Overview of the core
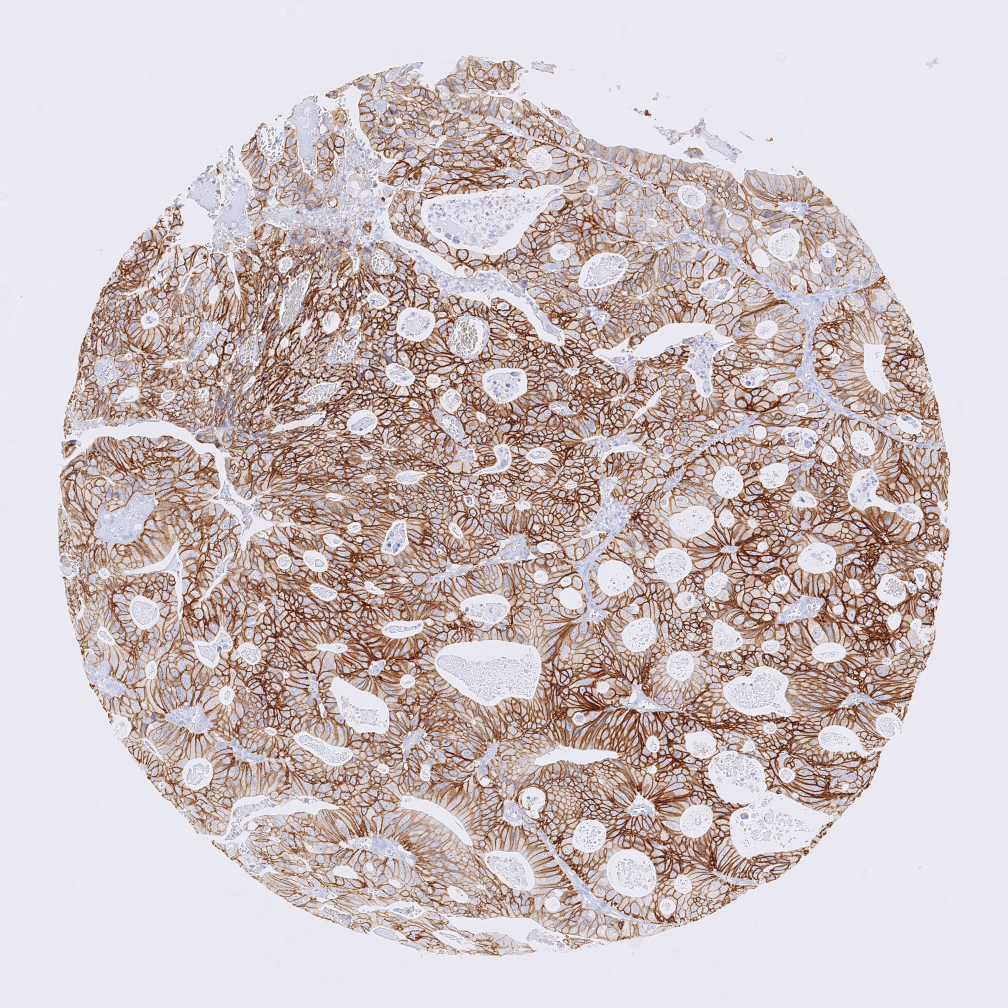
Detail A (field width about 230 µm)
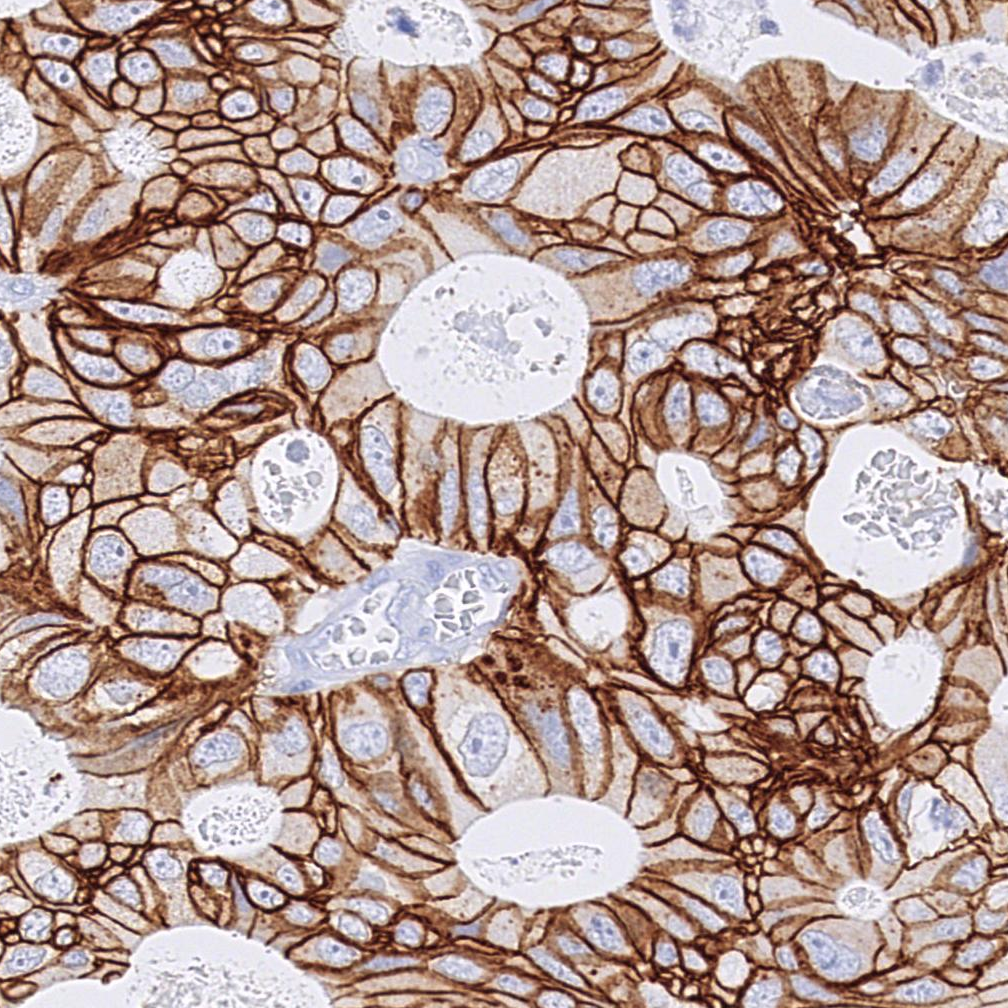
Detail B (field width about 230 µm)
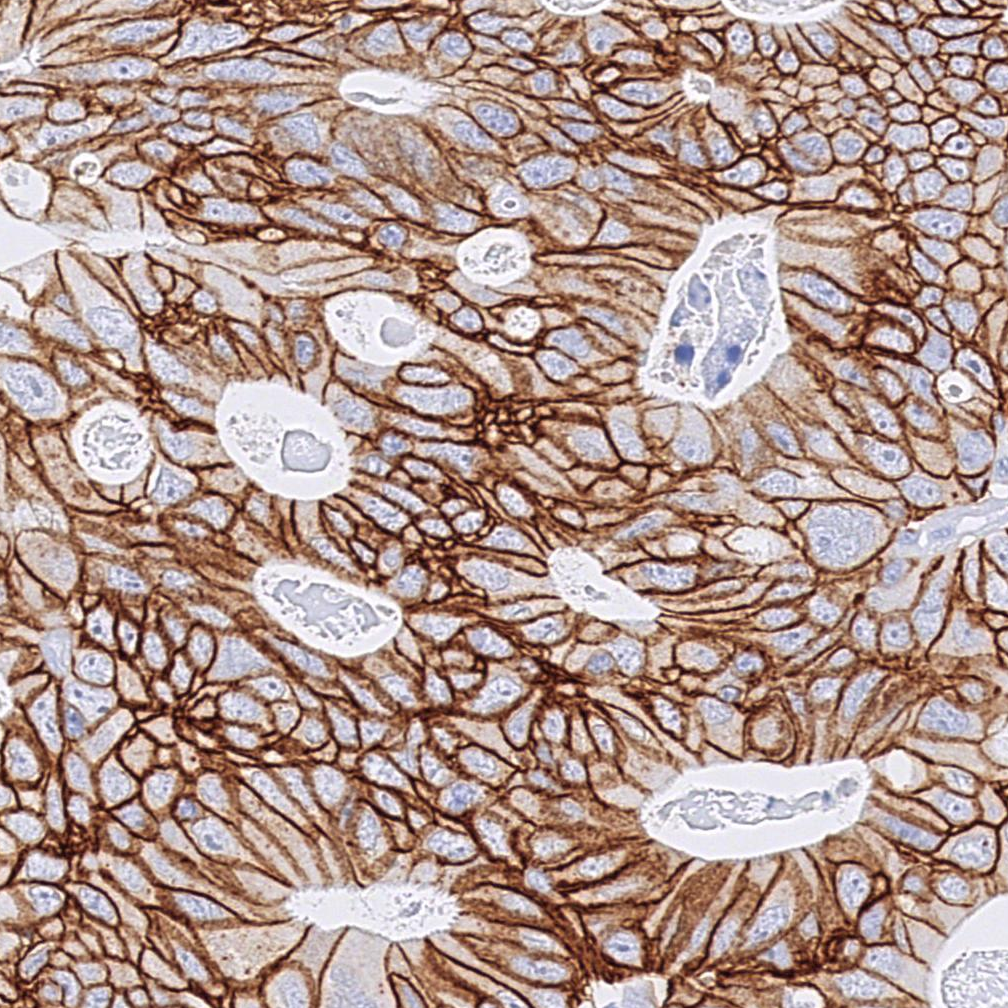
Tissue core of gastroesophageal adenocarcinoma, HER2 immunostain.
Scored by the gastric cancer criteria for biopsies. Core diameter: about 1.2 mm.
HER2 IHC score: 3+
Interpretation: positive